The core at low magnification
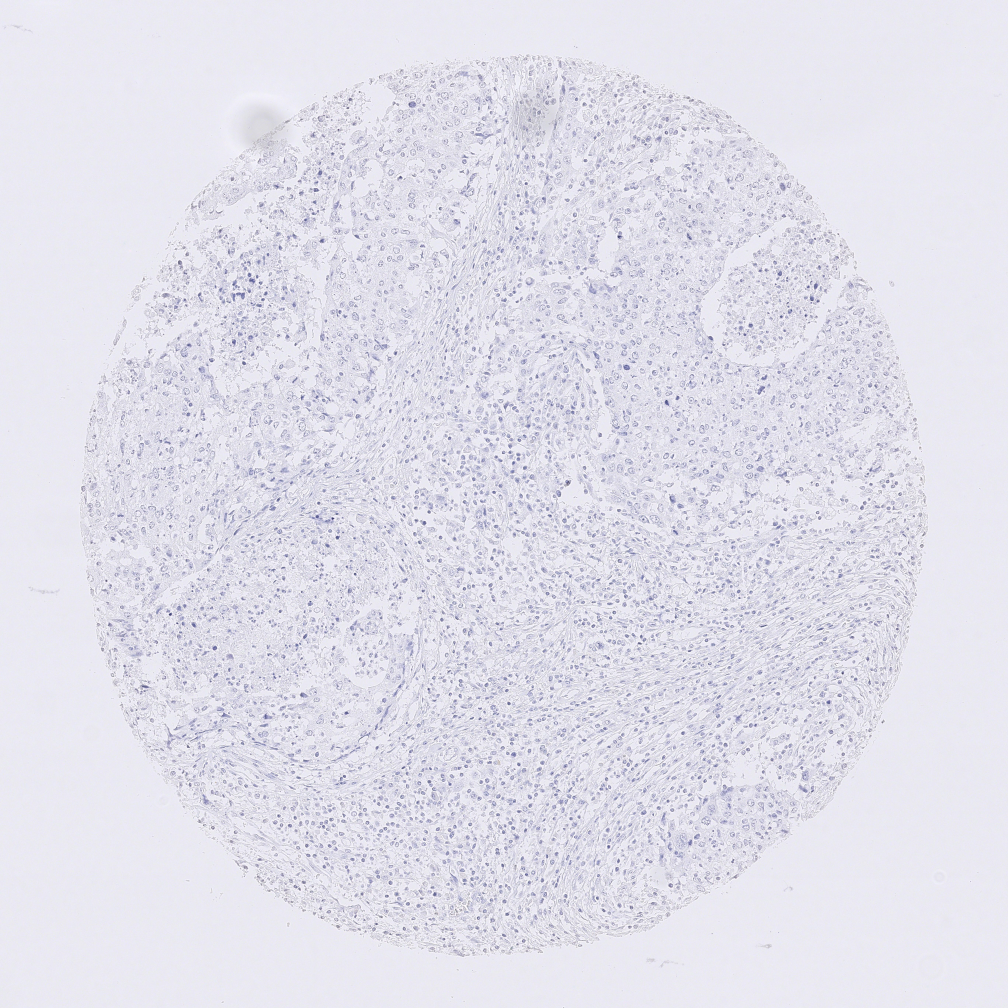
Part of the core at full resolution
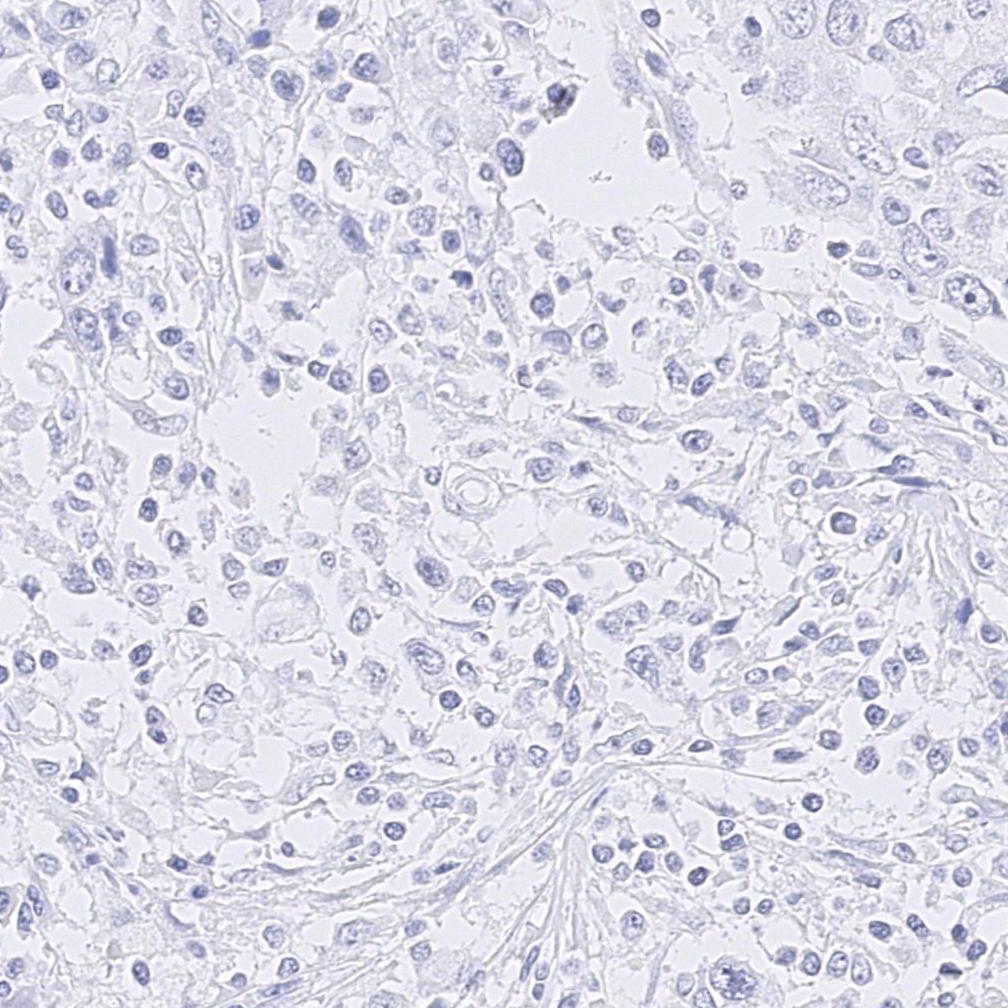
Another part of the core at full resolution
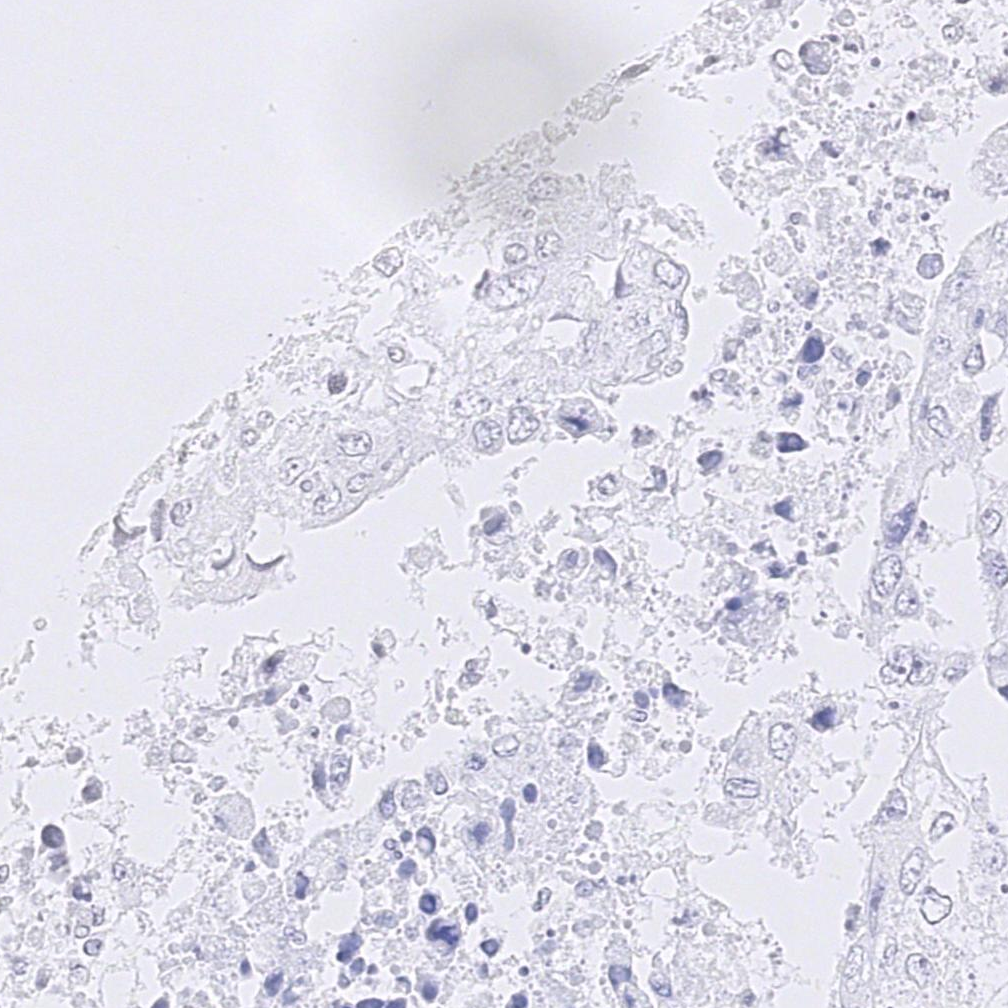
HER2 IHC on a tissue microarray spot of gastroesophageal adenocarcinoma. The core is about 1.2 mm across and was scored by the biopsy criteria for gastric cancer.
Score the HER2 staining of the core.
IHC score 0, defined as no membrane staining, or staining in fewer than 5 tumor cells. The result is negative.